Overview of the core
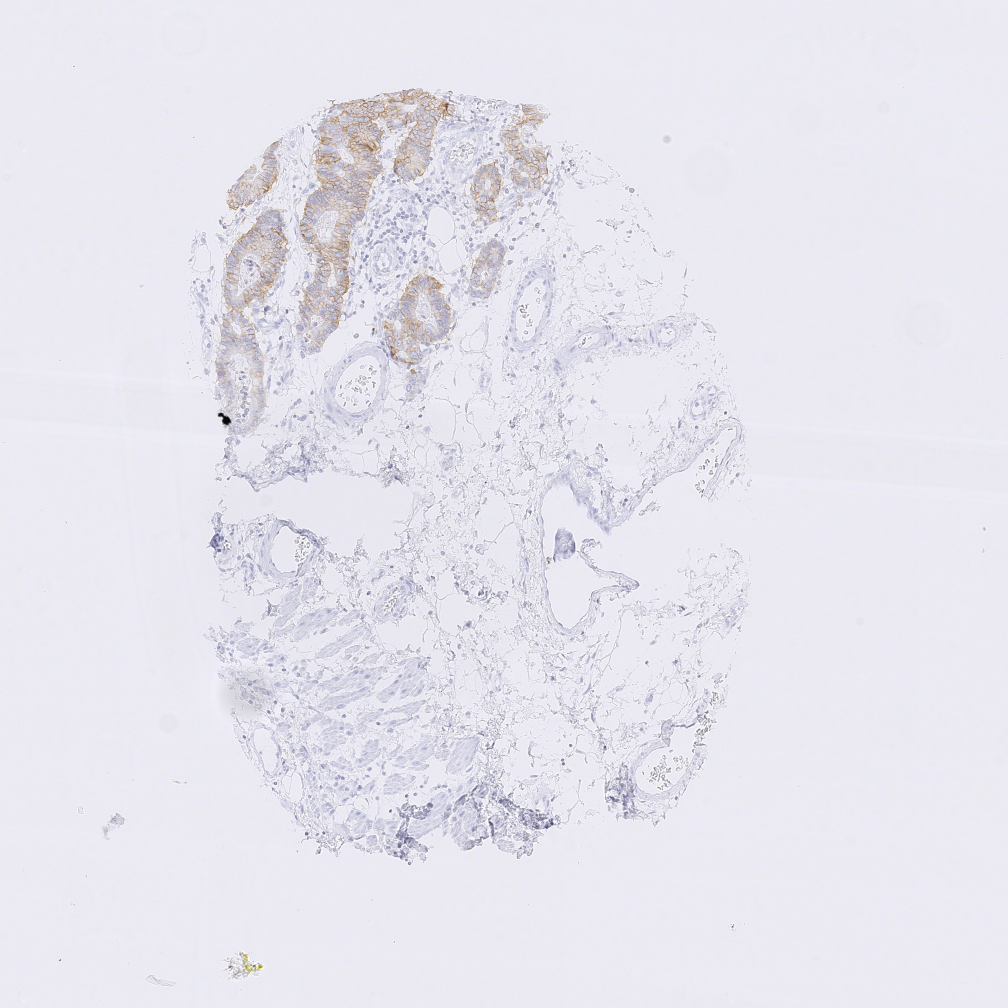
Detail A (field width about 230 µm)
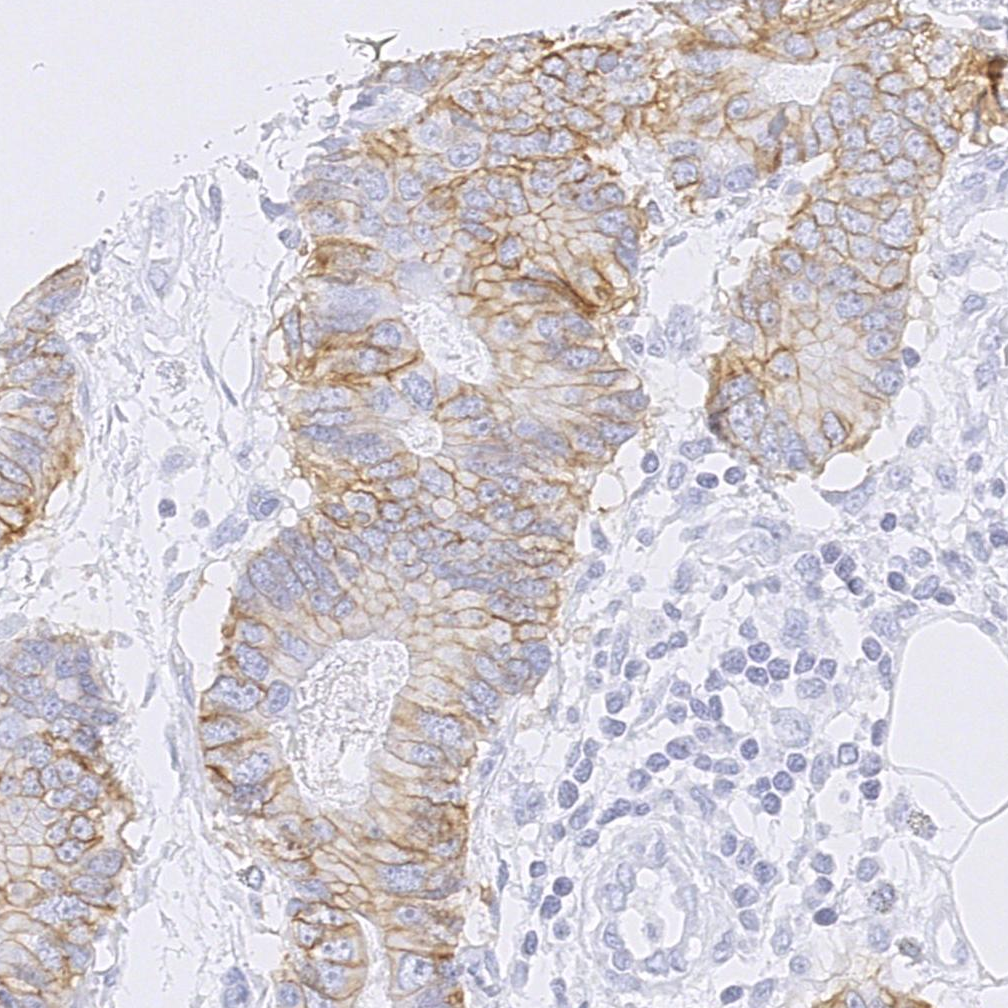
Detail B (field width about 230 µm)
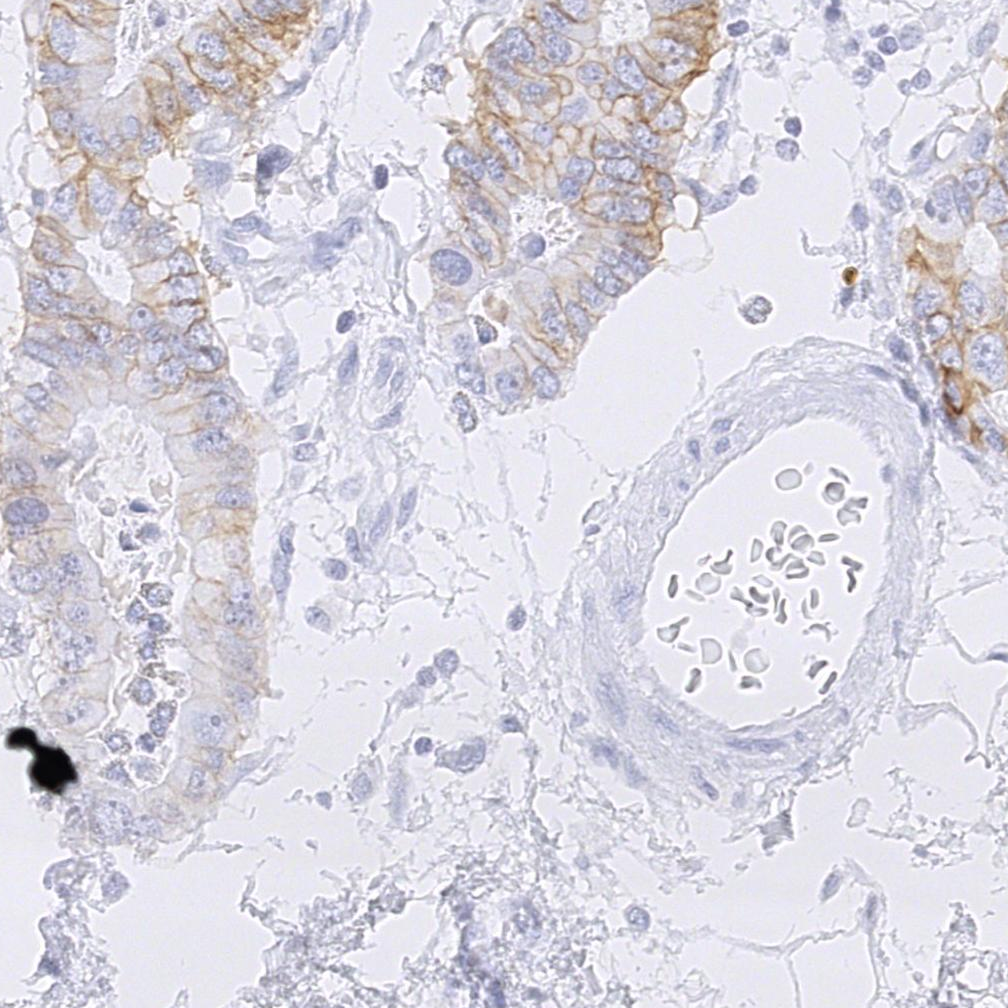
Tissue core of gastroesophageal adenocarcinoma, HER2 immunostain.
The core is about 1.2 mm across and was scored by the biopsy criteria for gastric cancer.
HER2 score 2+, equivocal.
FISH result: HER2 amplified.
Final HER2 status: positive.